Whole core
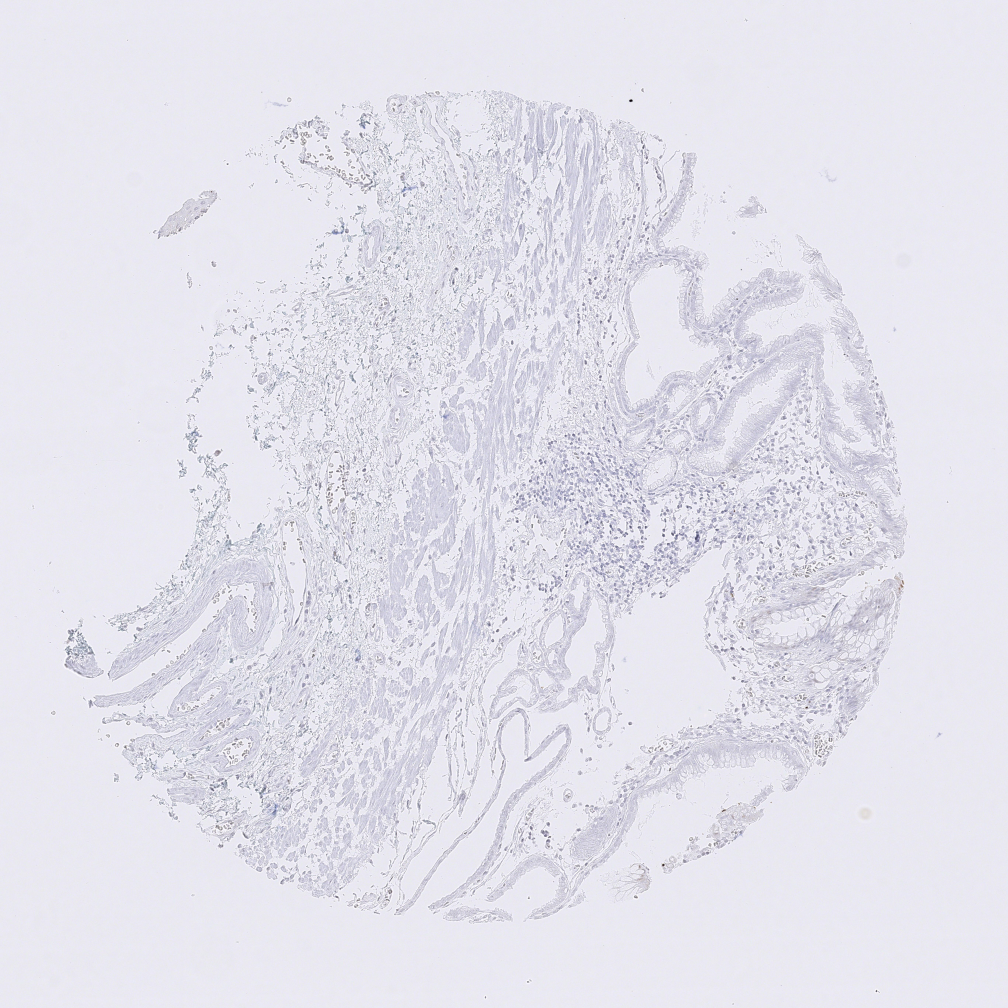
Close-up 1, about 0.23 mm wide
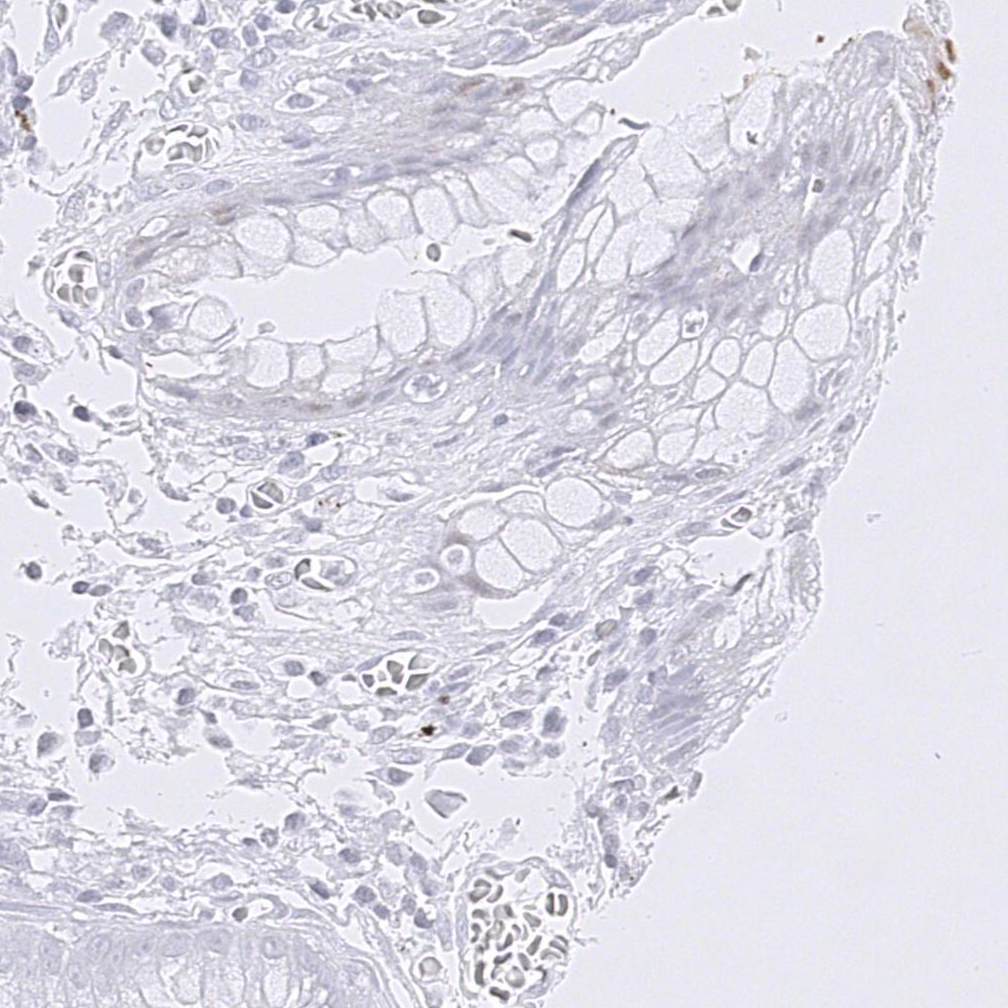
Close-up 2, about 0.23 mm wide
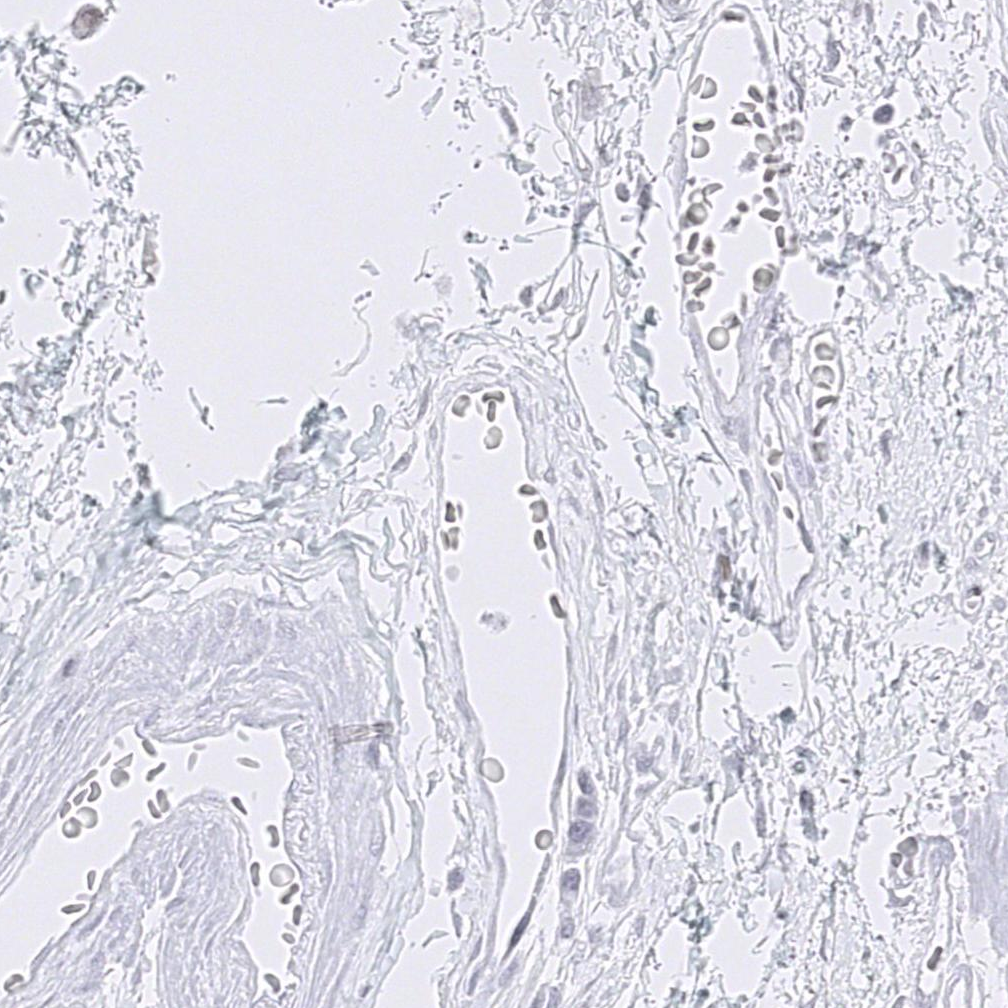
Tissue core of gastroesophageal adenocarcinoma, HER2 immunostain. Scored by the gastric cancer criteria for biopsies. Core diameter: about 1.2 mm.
Negative for HER2 by immunohistochemistry (score 0).